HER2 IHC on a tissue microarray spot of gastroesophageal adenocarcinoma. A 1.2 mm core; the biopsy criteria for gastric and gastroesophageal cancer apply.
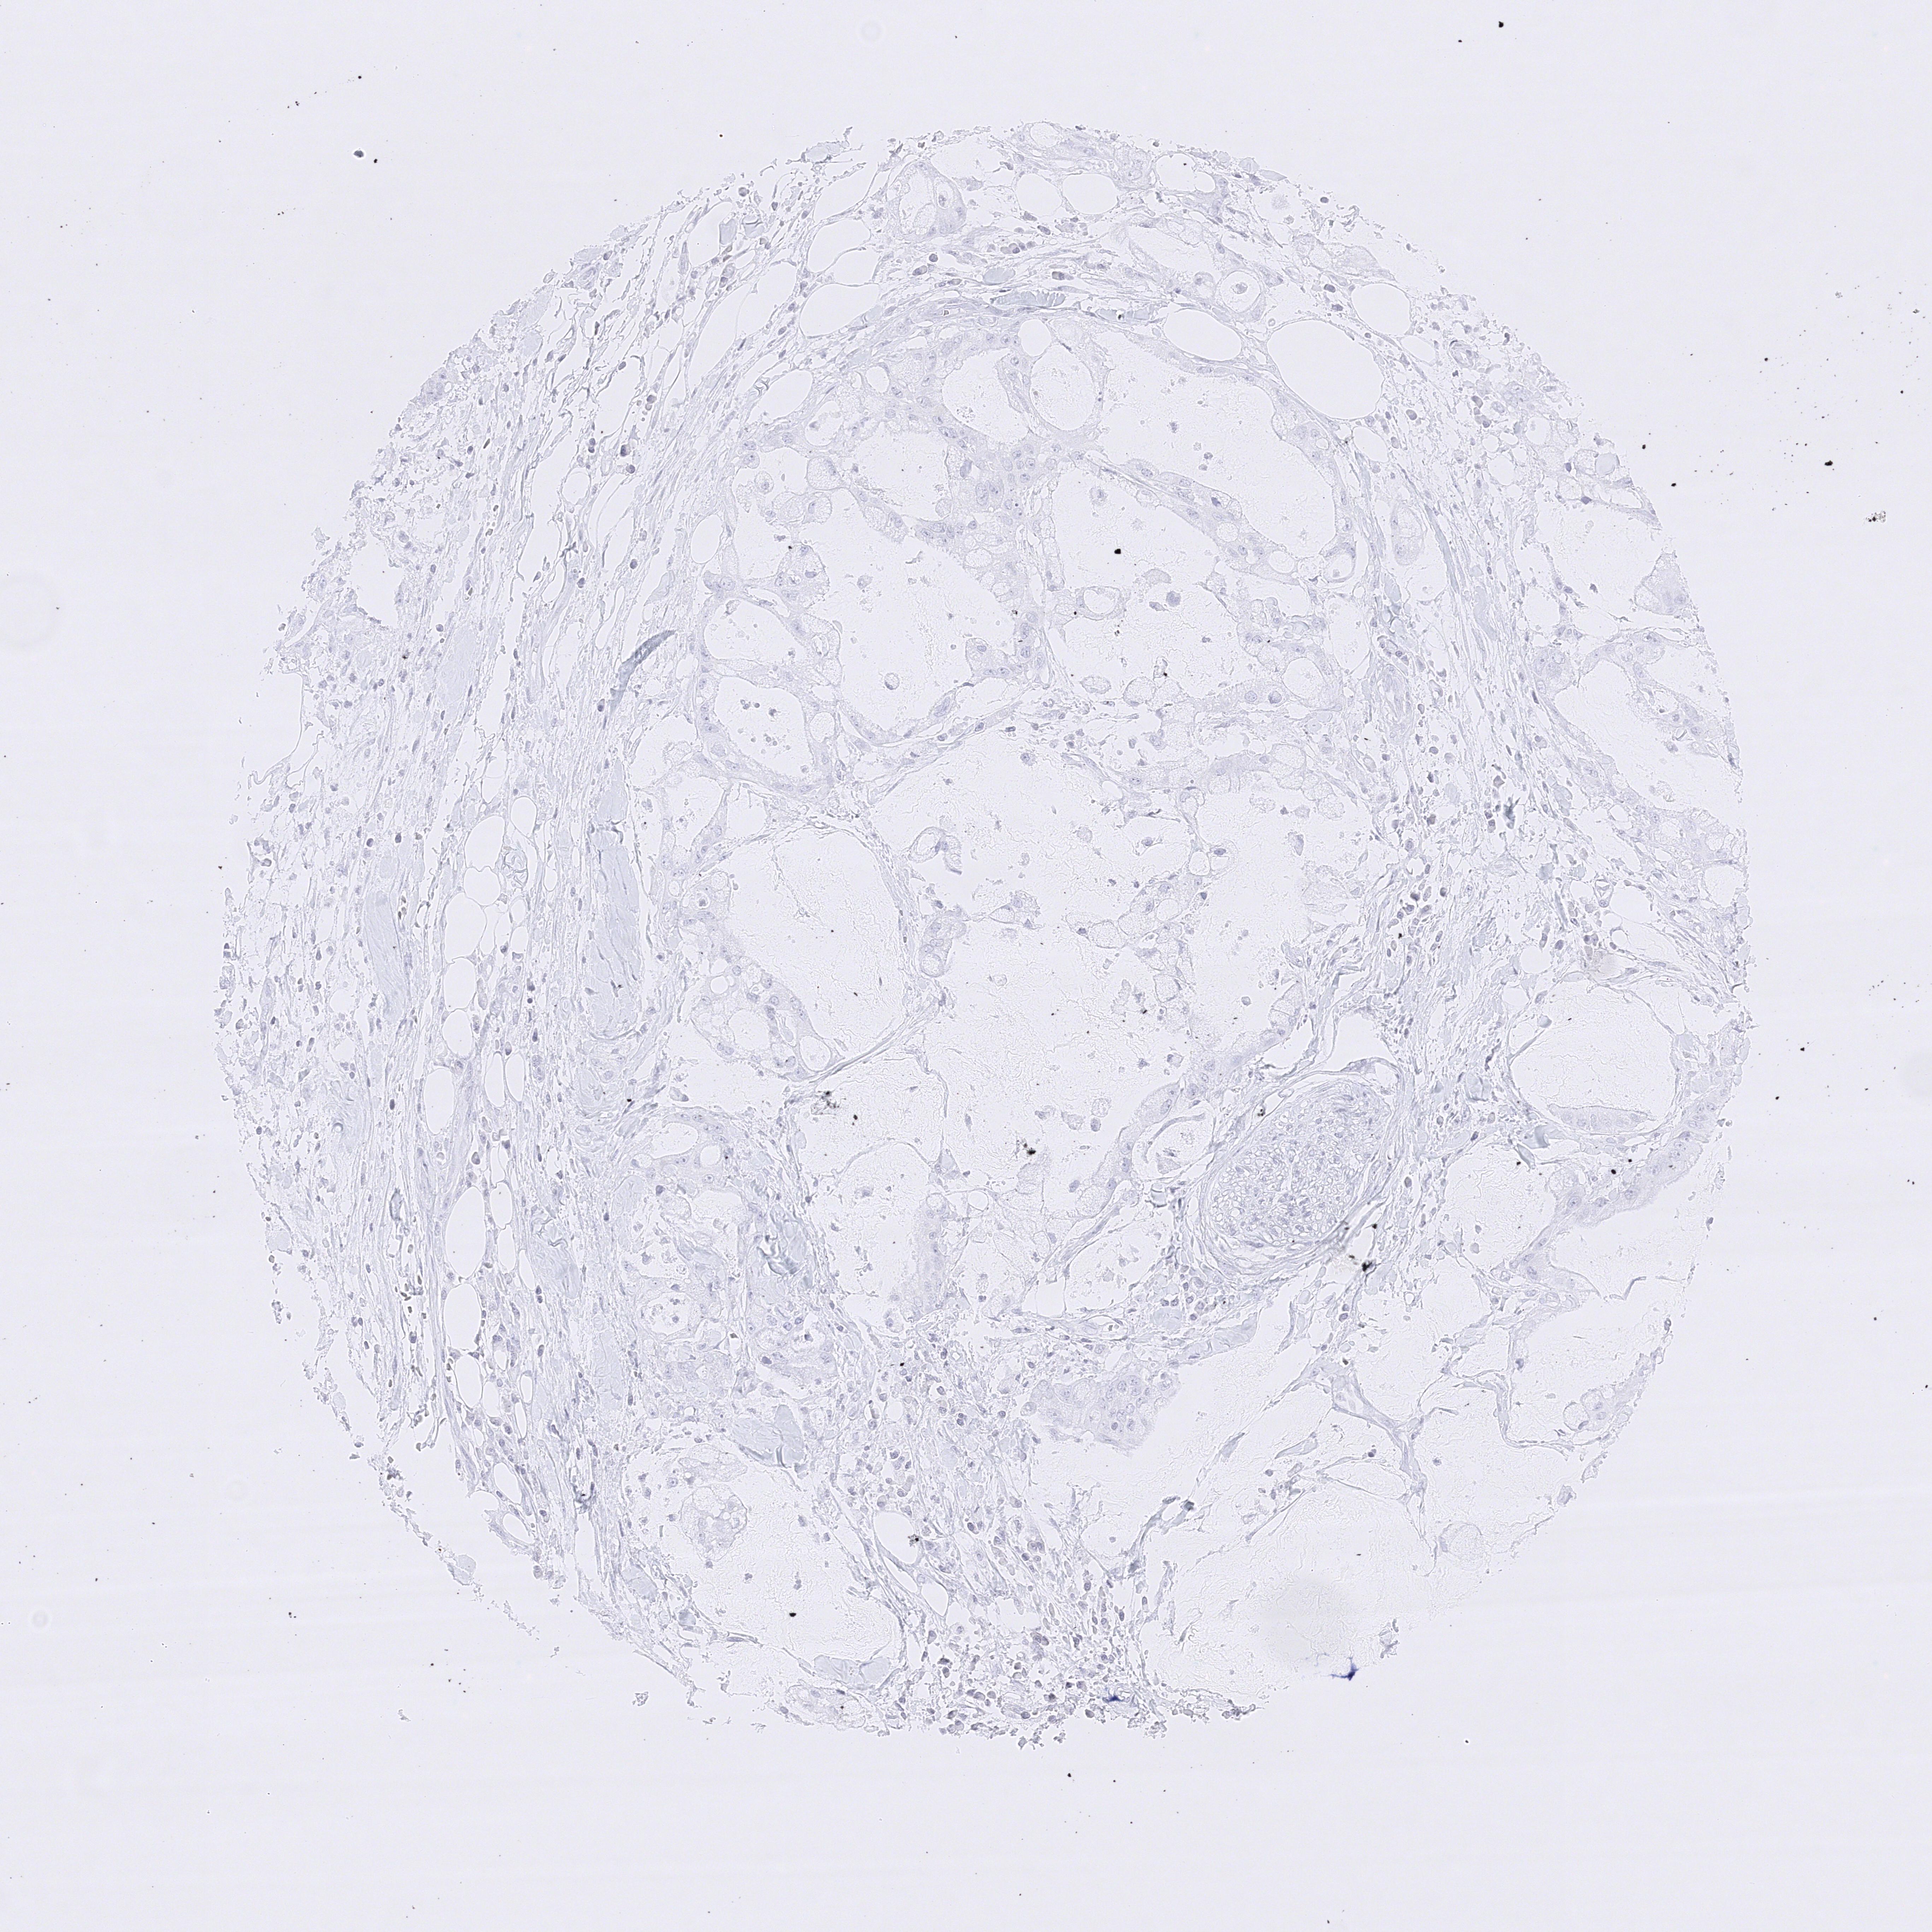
HER2 score: 0 (negative).